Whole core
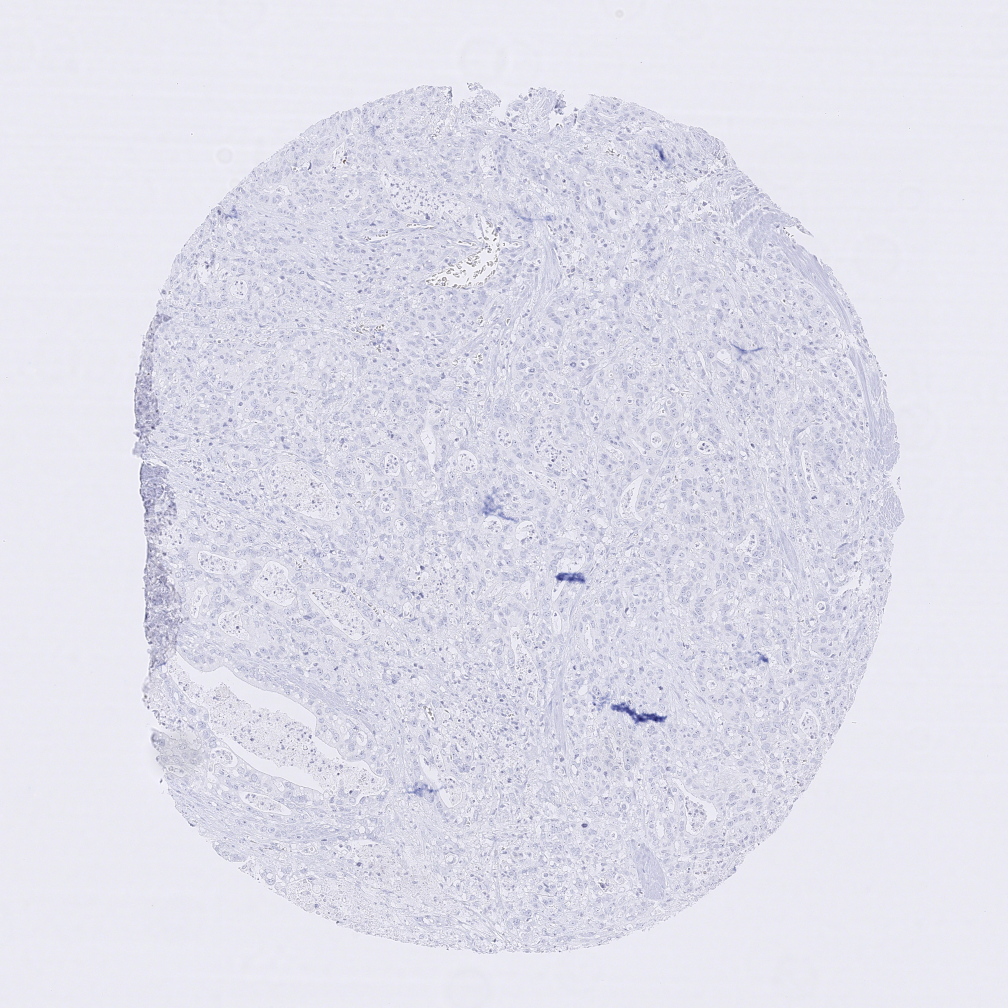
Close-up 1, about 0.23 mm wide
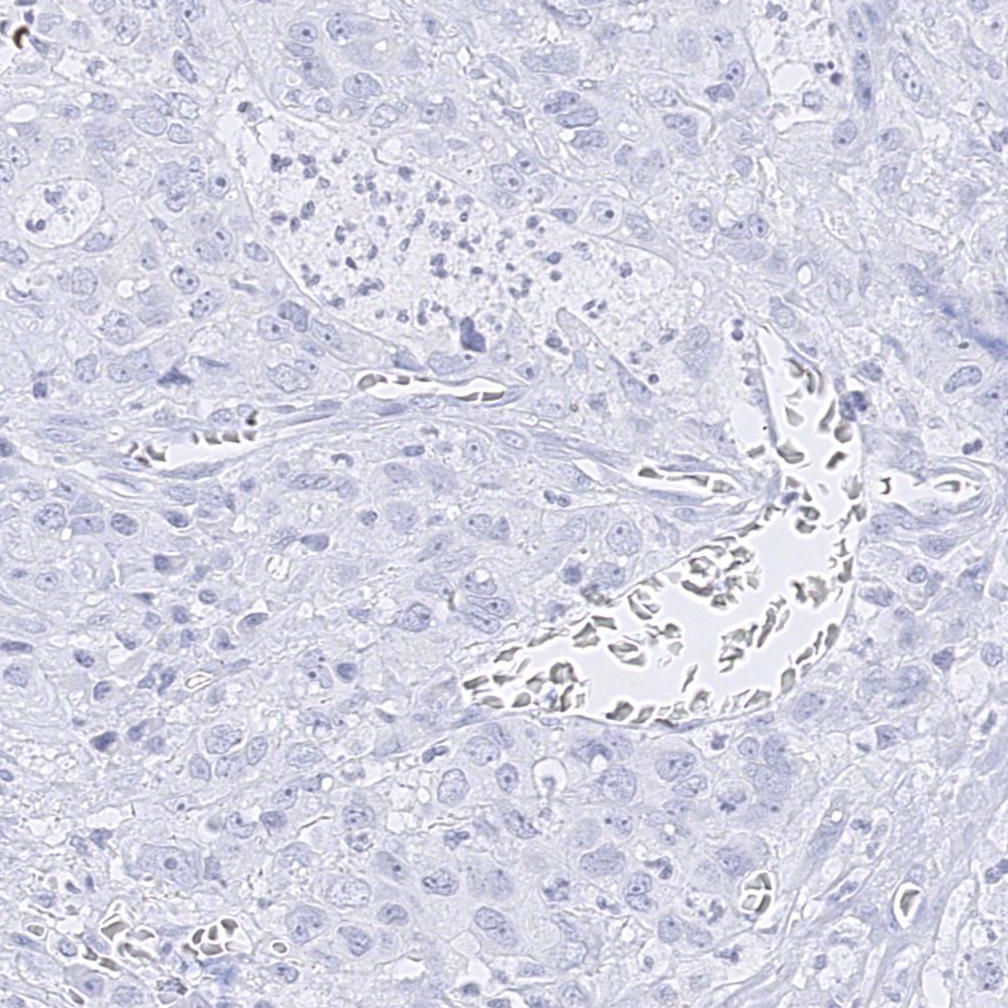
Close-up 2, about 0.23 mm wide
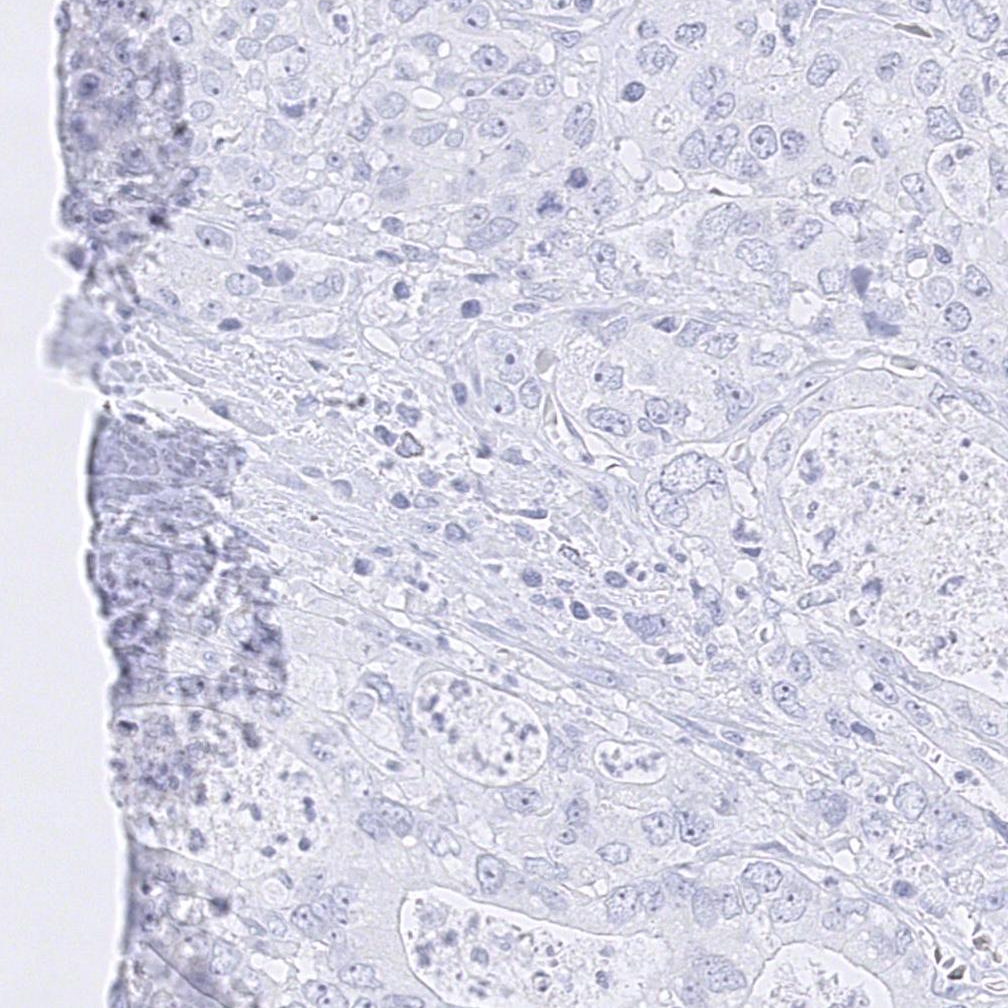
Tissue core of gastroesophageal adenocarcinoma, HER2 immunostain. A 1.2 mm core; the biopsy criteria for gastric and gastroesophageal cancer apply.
HER2 IHC score: 0, negative. This score means no membrane staining, or staining in fewer than 5 tumor cells.